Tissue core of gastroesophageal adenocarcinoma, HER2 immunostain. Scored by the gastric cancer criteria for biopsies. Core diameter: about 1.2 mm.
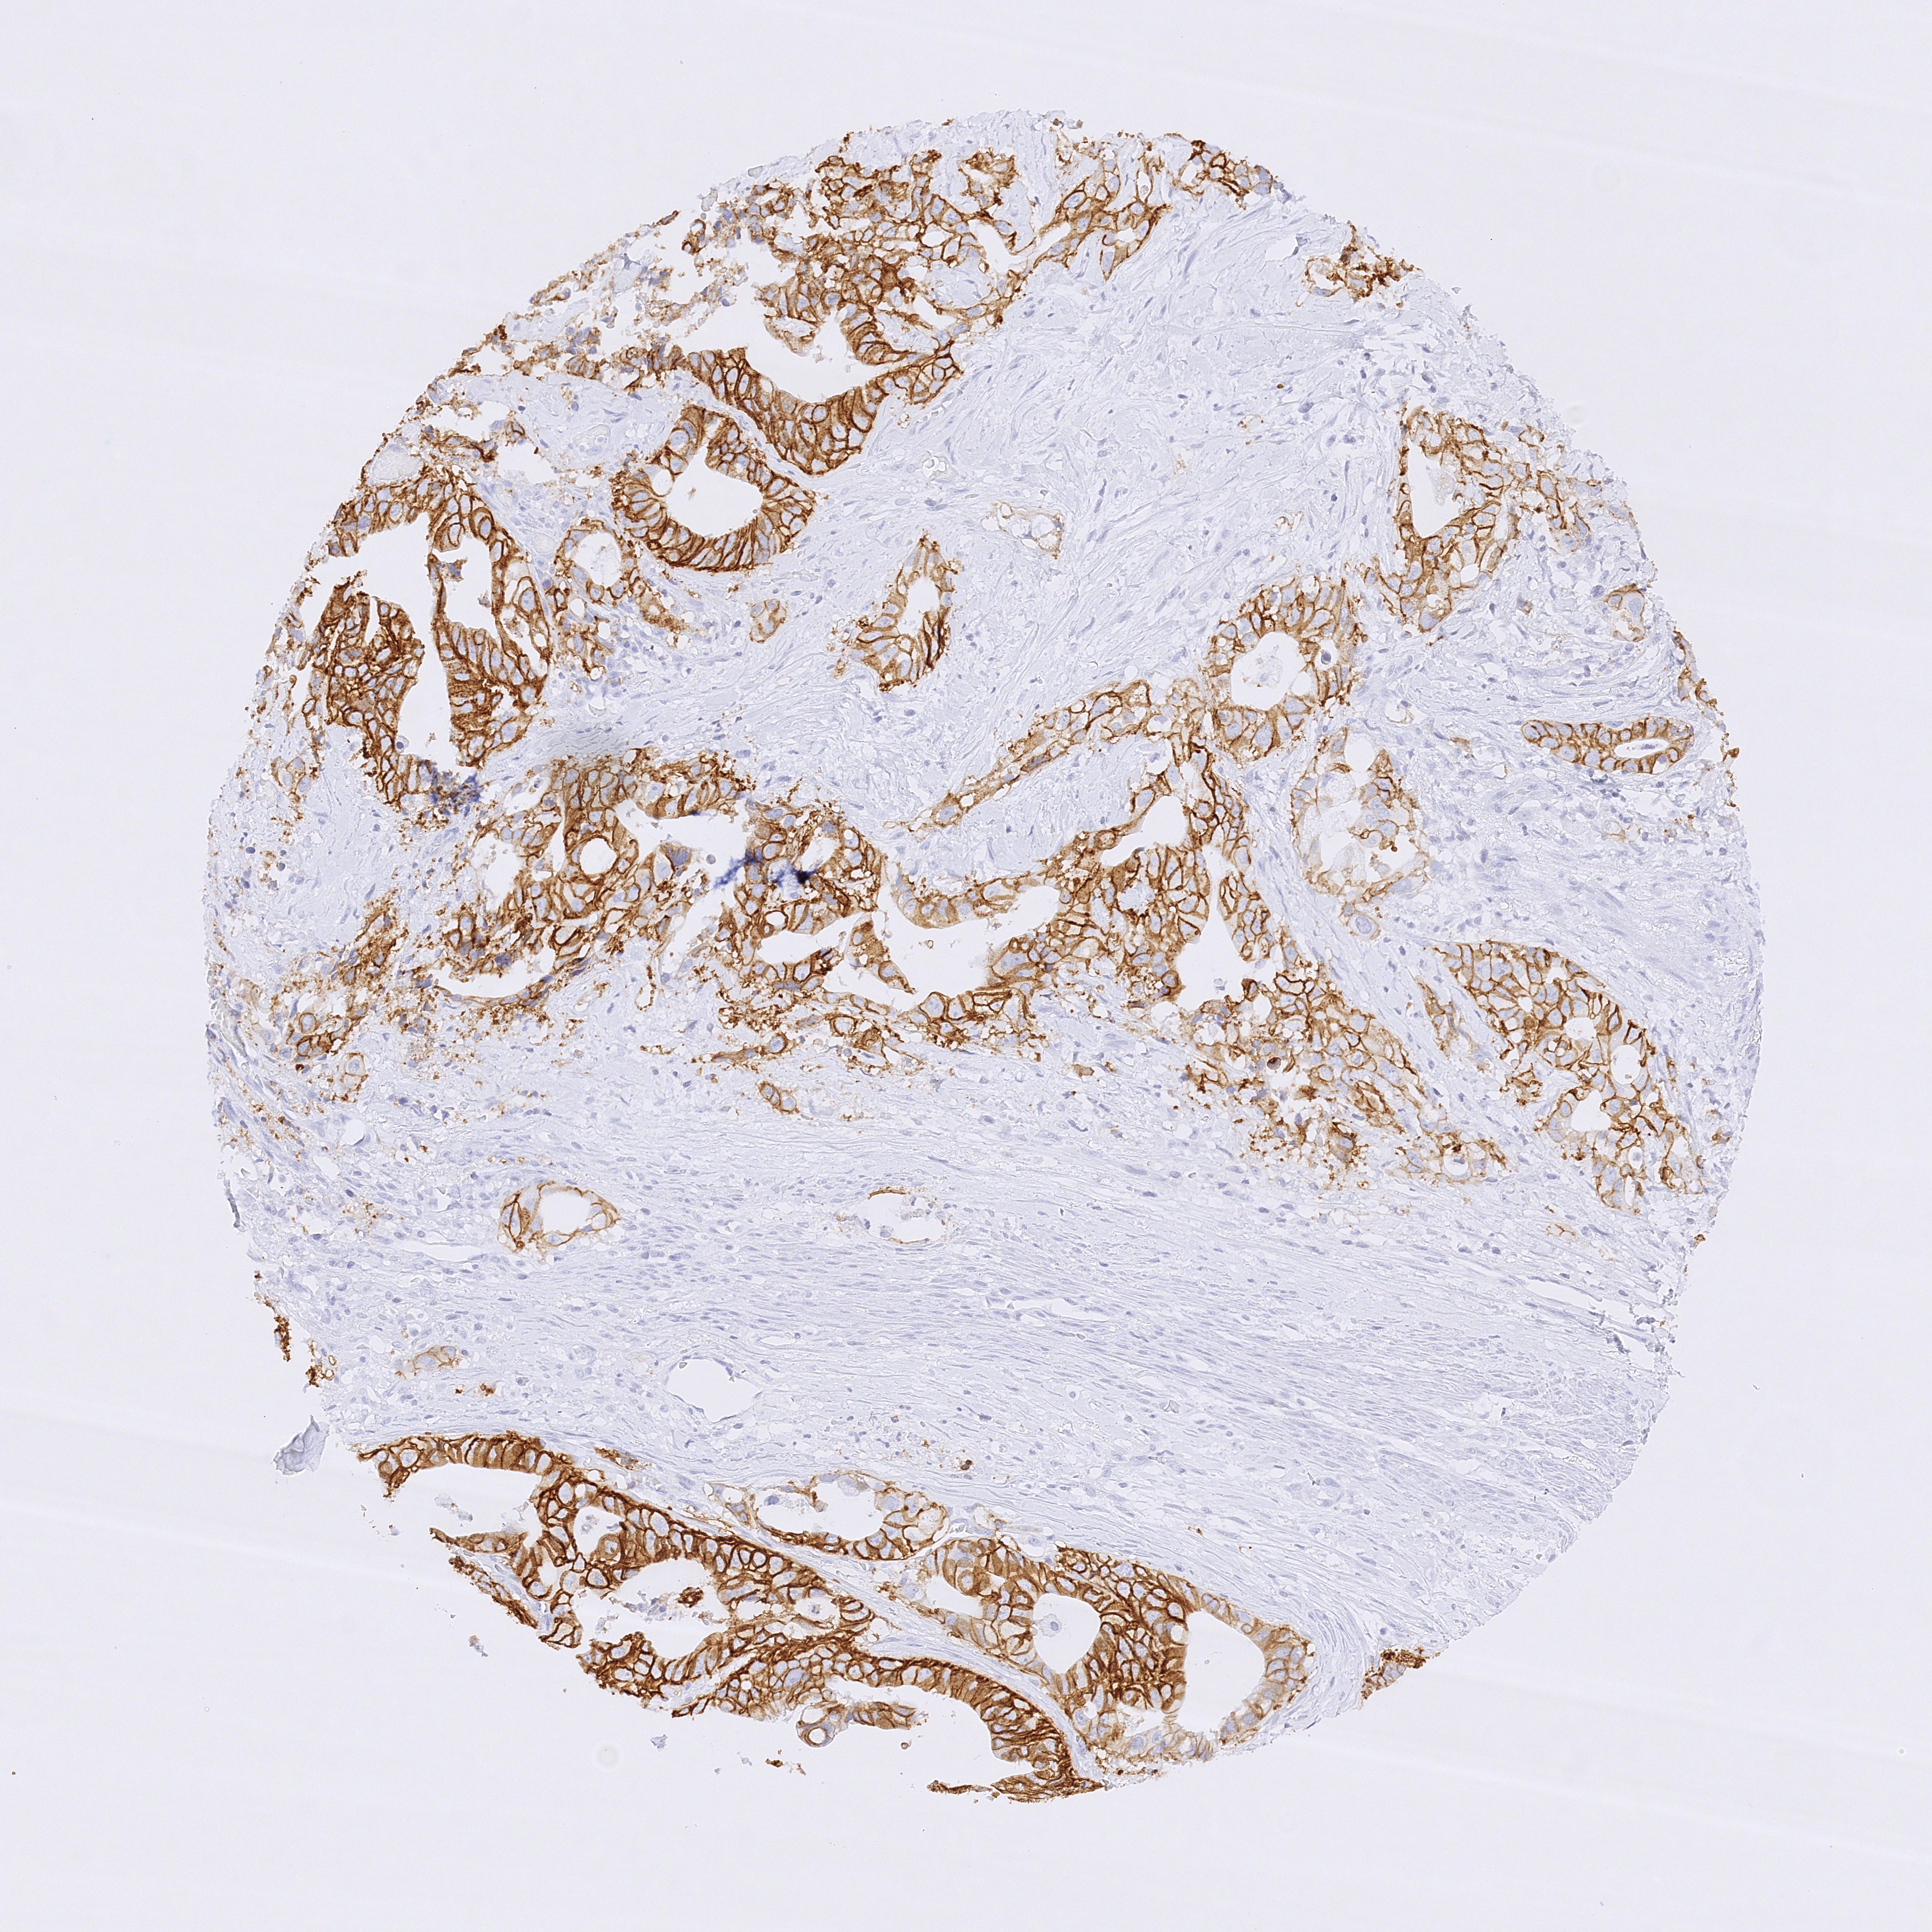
HER2 IHC score: 3+
Interpretation: positive